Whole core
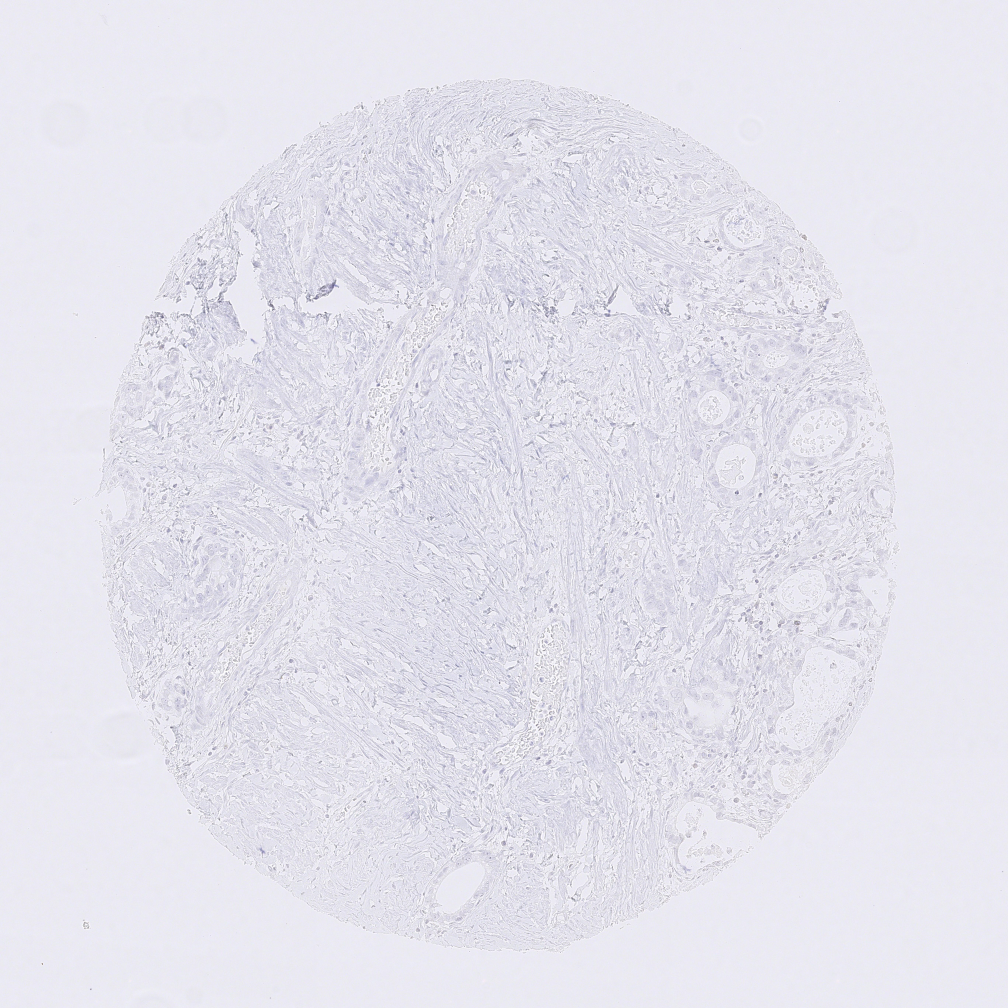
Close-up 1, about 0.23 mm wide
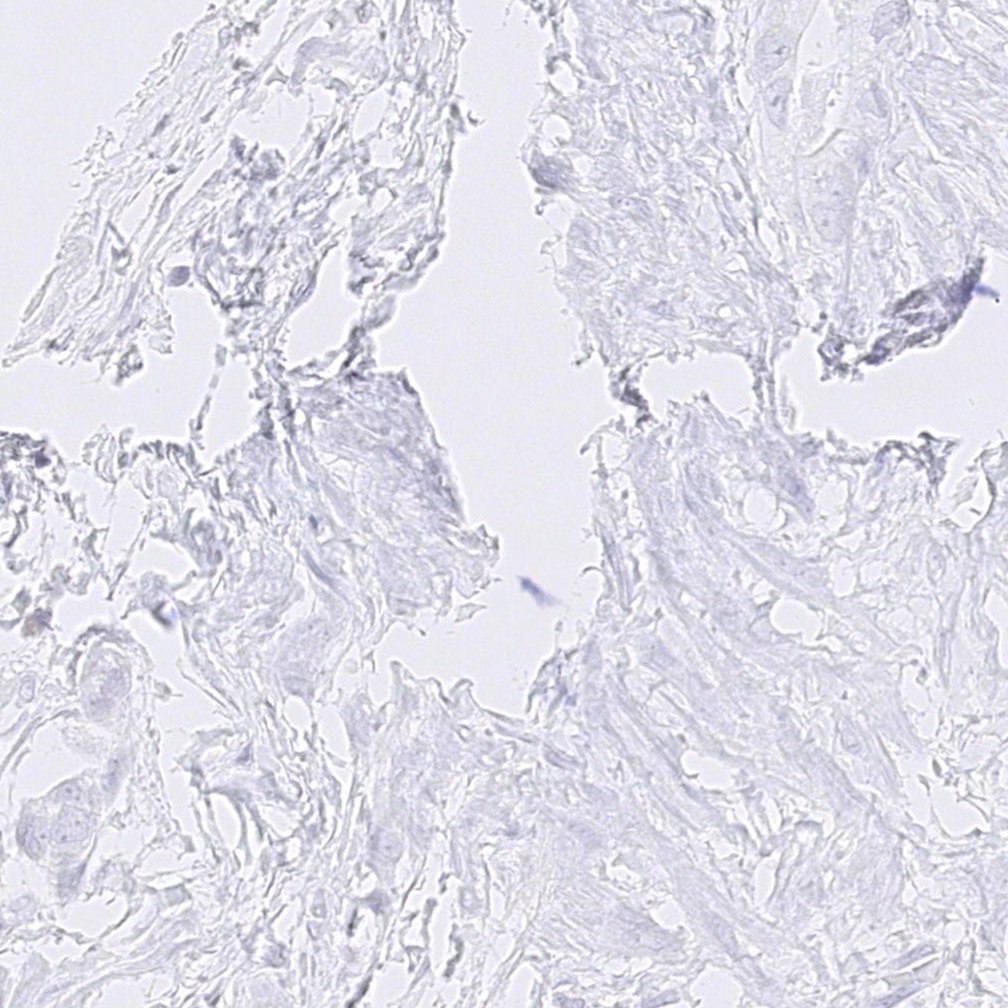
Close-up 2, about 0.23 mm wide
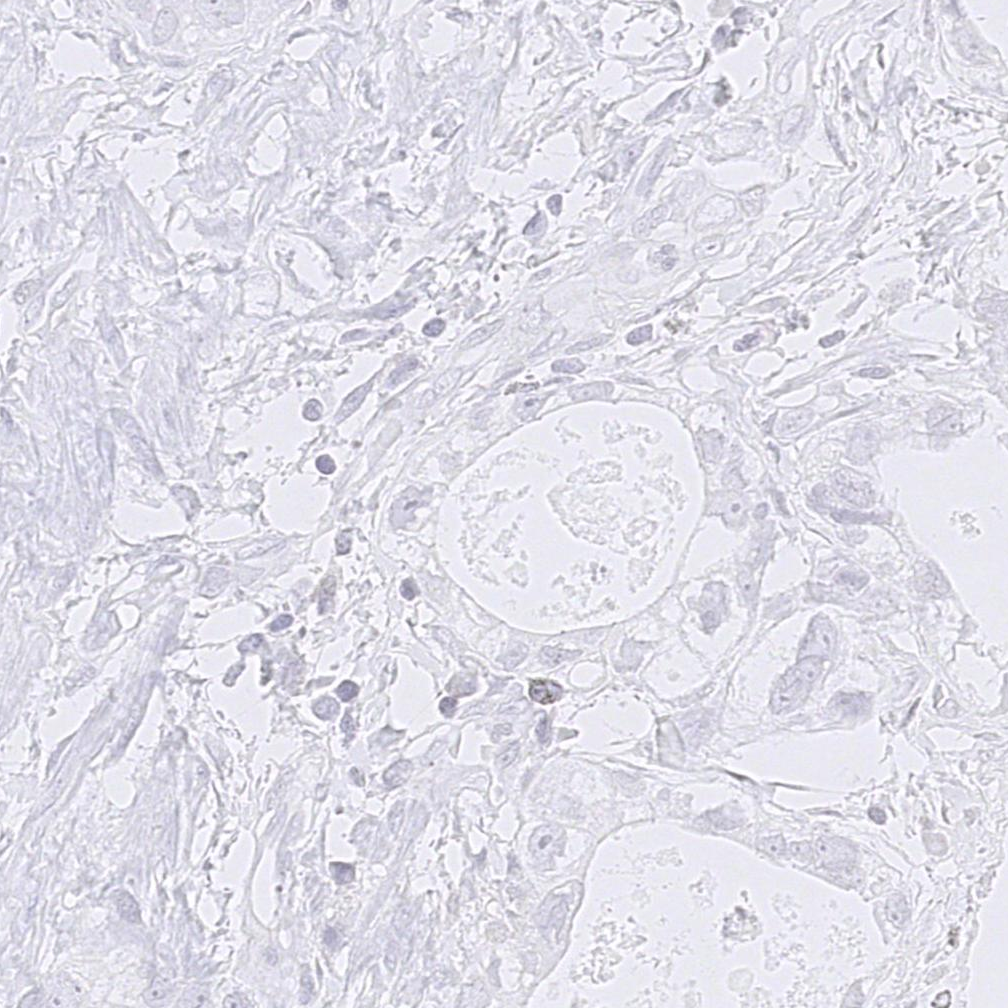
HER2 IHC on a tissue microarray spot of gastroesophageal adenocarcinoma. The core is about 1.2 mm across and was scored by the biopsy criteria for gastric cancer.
Score 0, which is negative.